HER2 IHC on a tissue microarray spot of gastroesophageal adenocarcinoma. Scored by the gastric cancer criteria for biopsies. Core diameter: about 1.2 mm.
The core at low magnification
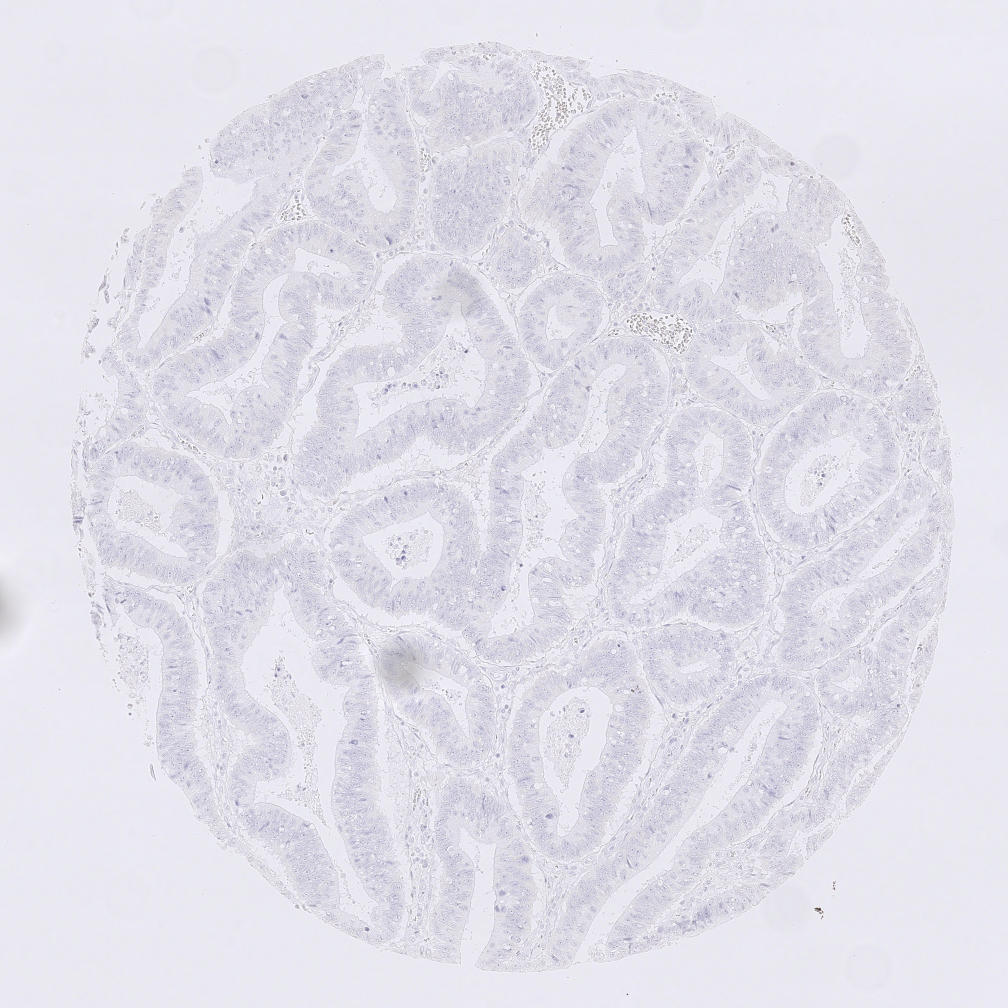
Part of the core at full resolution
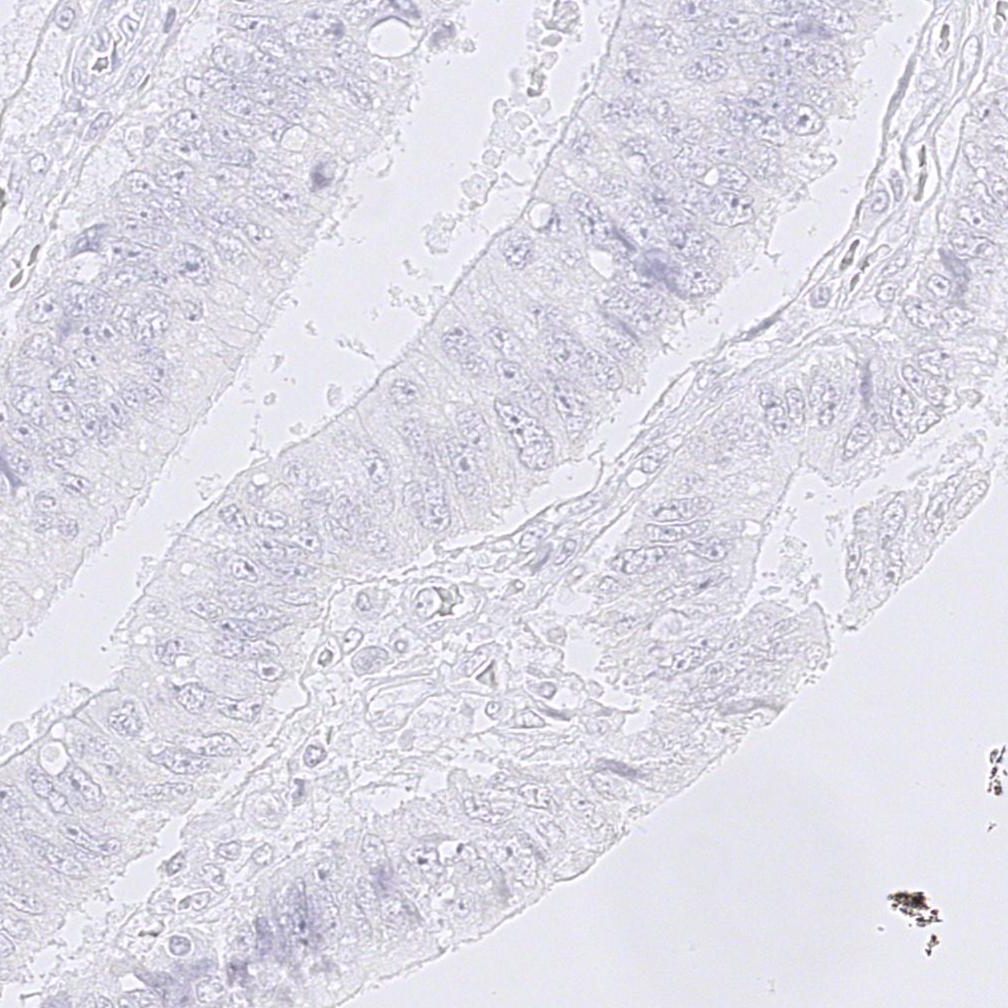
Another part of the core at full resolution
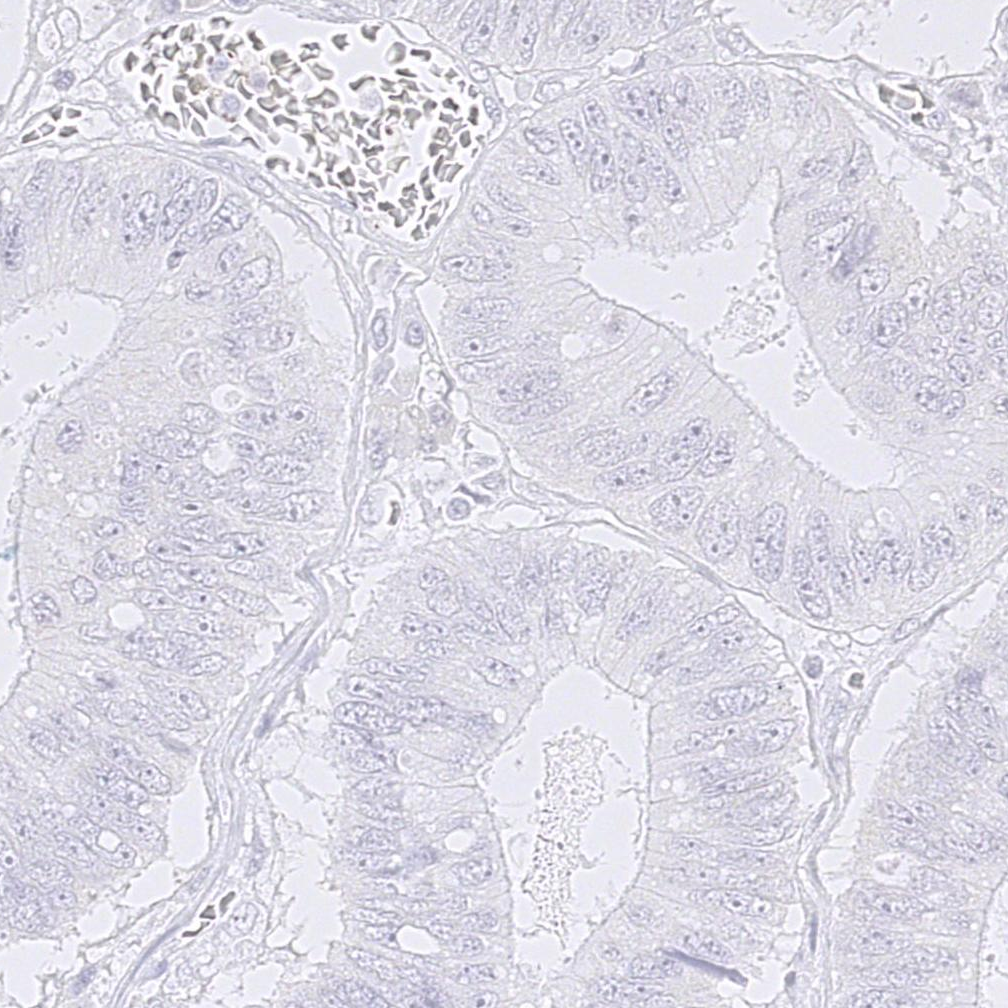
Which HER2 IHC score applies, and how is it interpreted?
HER2 IHC score: 0 (negative).